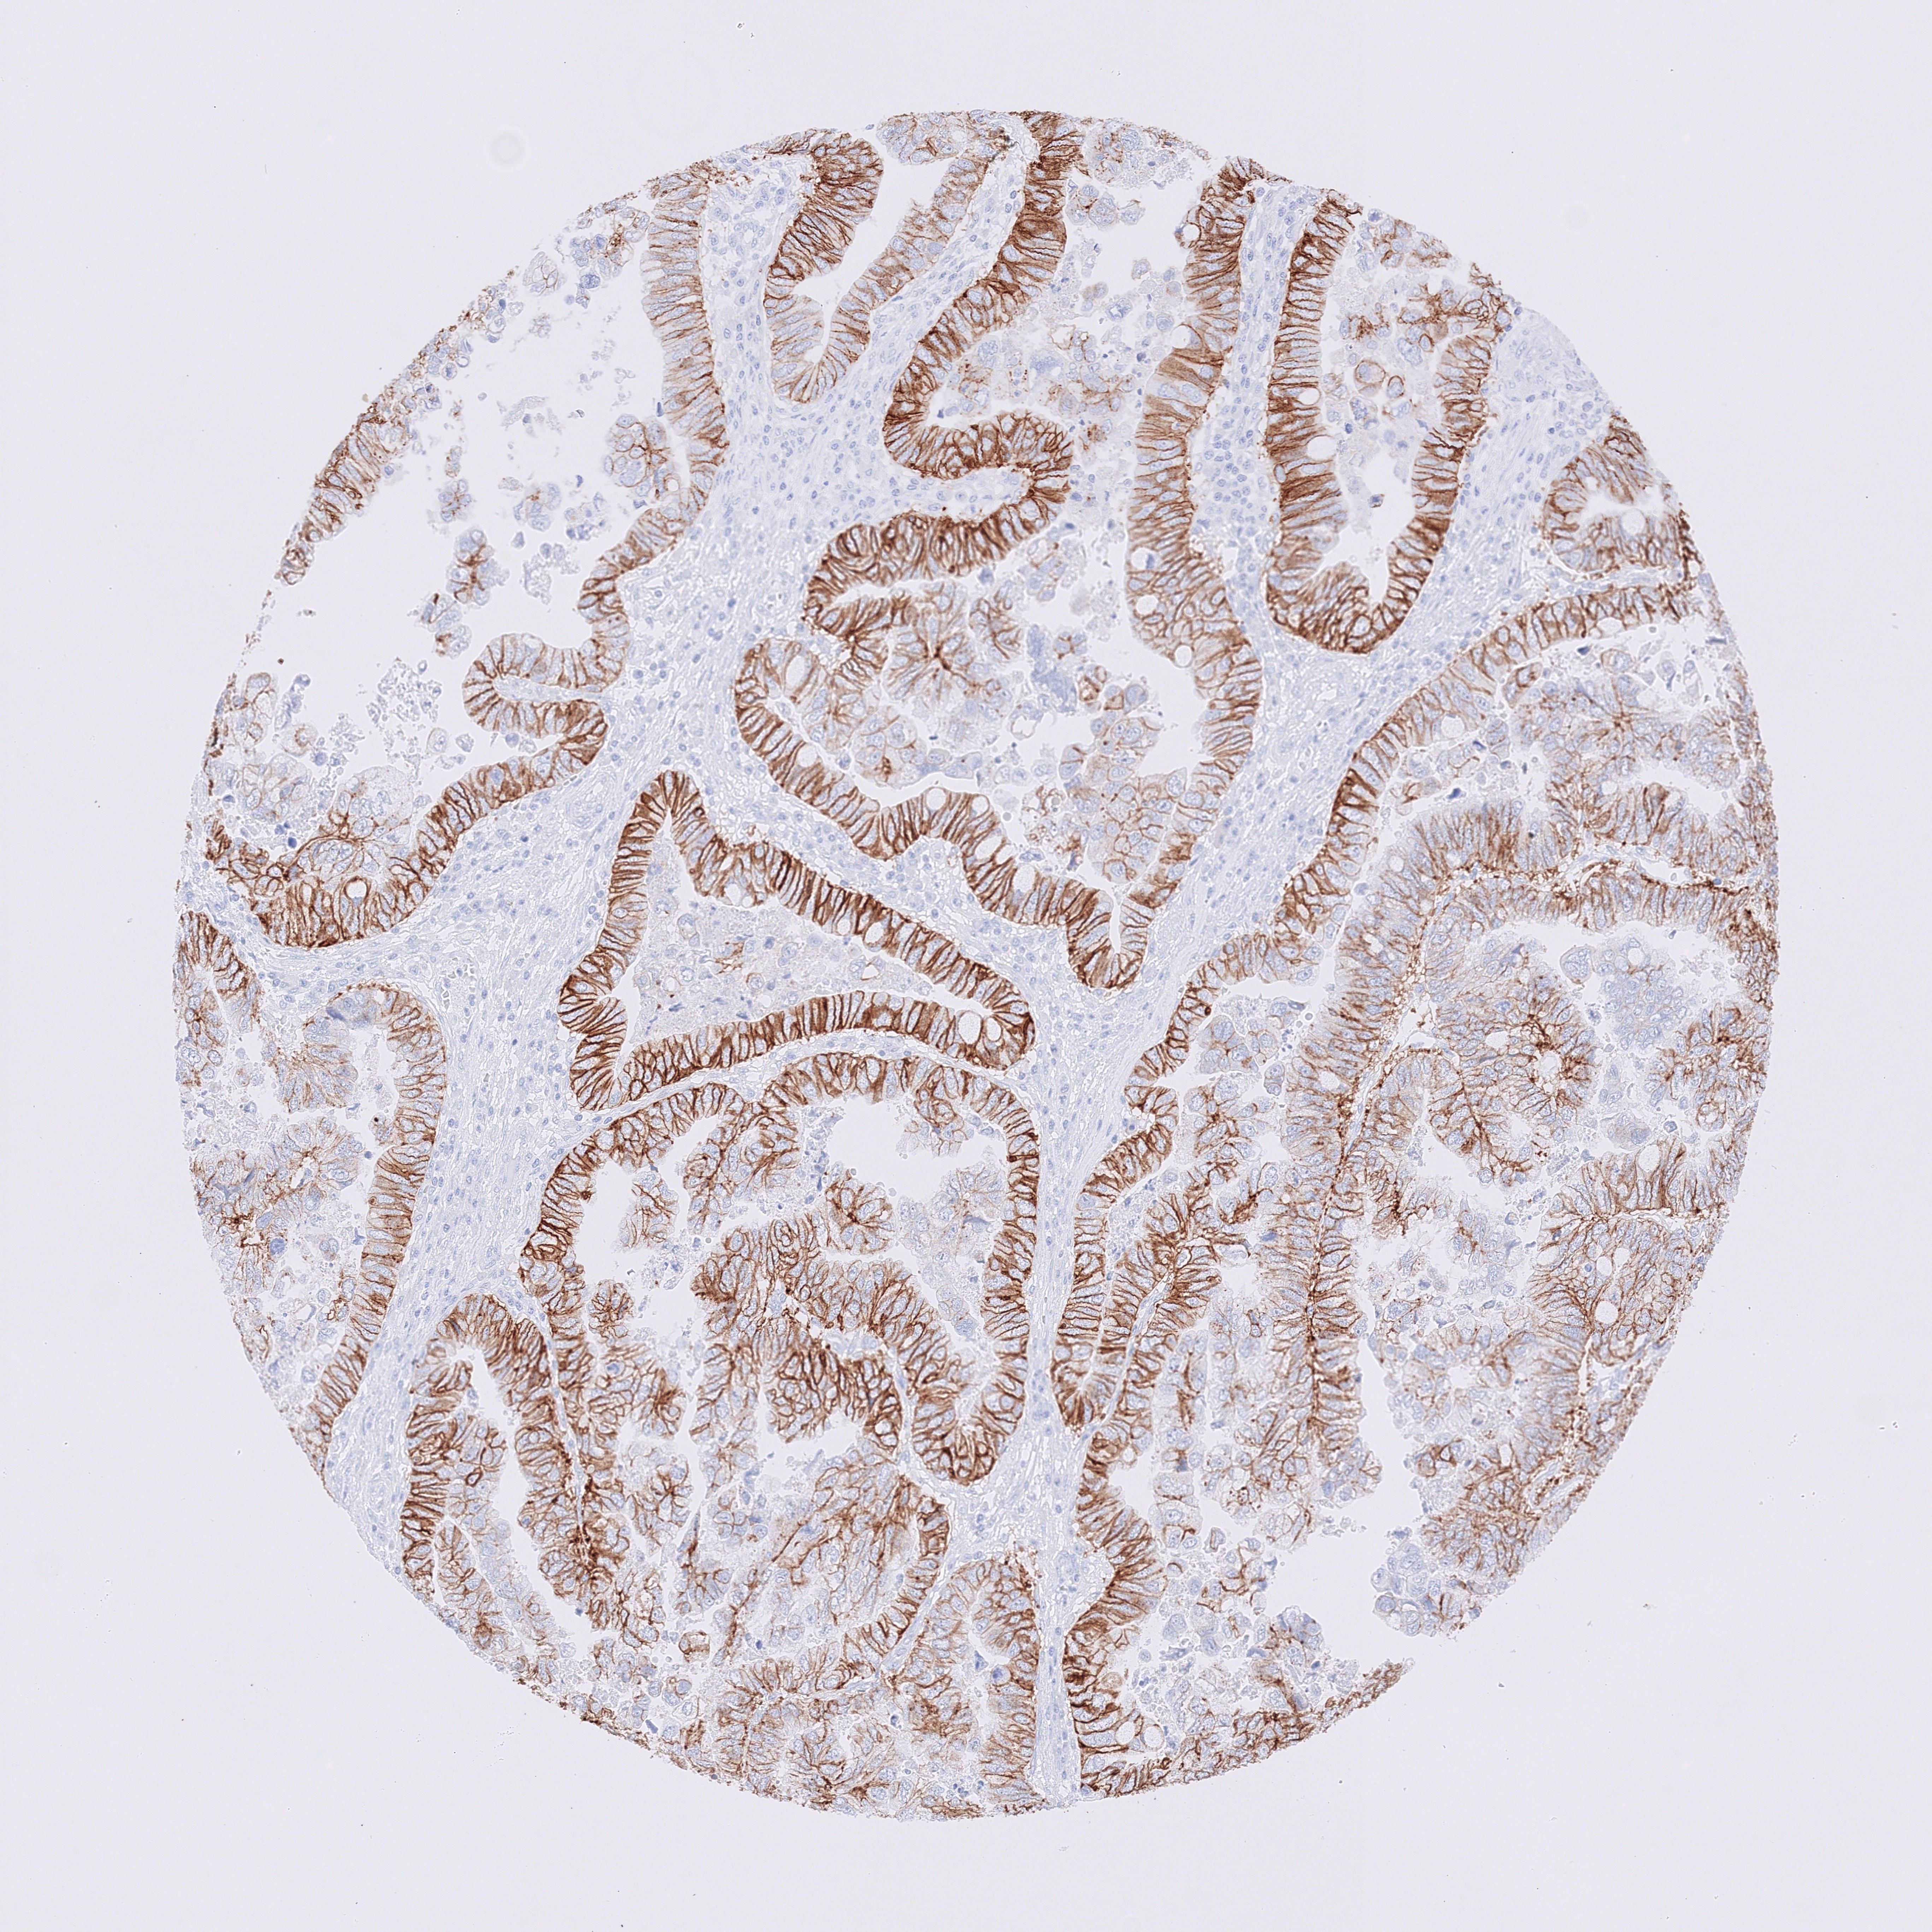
Gastroesophageal adenocarcinoma stained for HER2.
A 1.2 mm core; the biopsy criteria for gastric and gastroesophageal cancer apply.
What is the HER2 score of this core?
HER2 score 3+, positive.